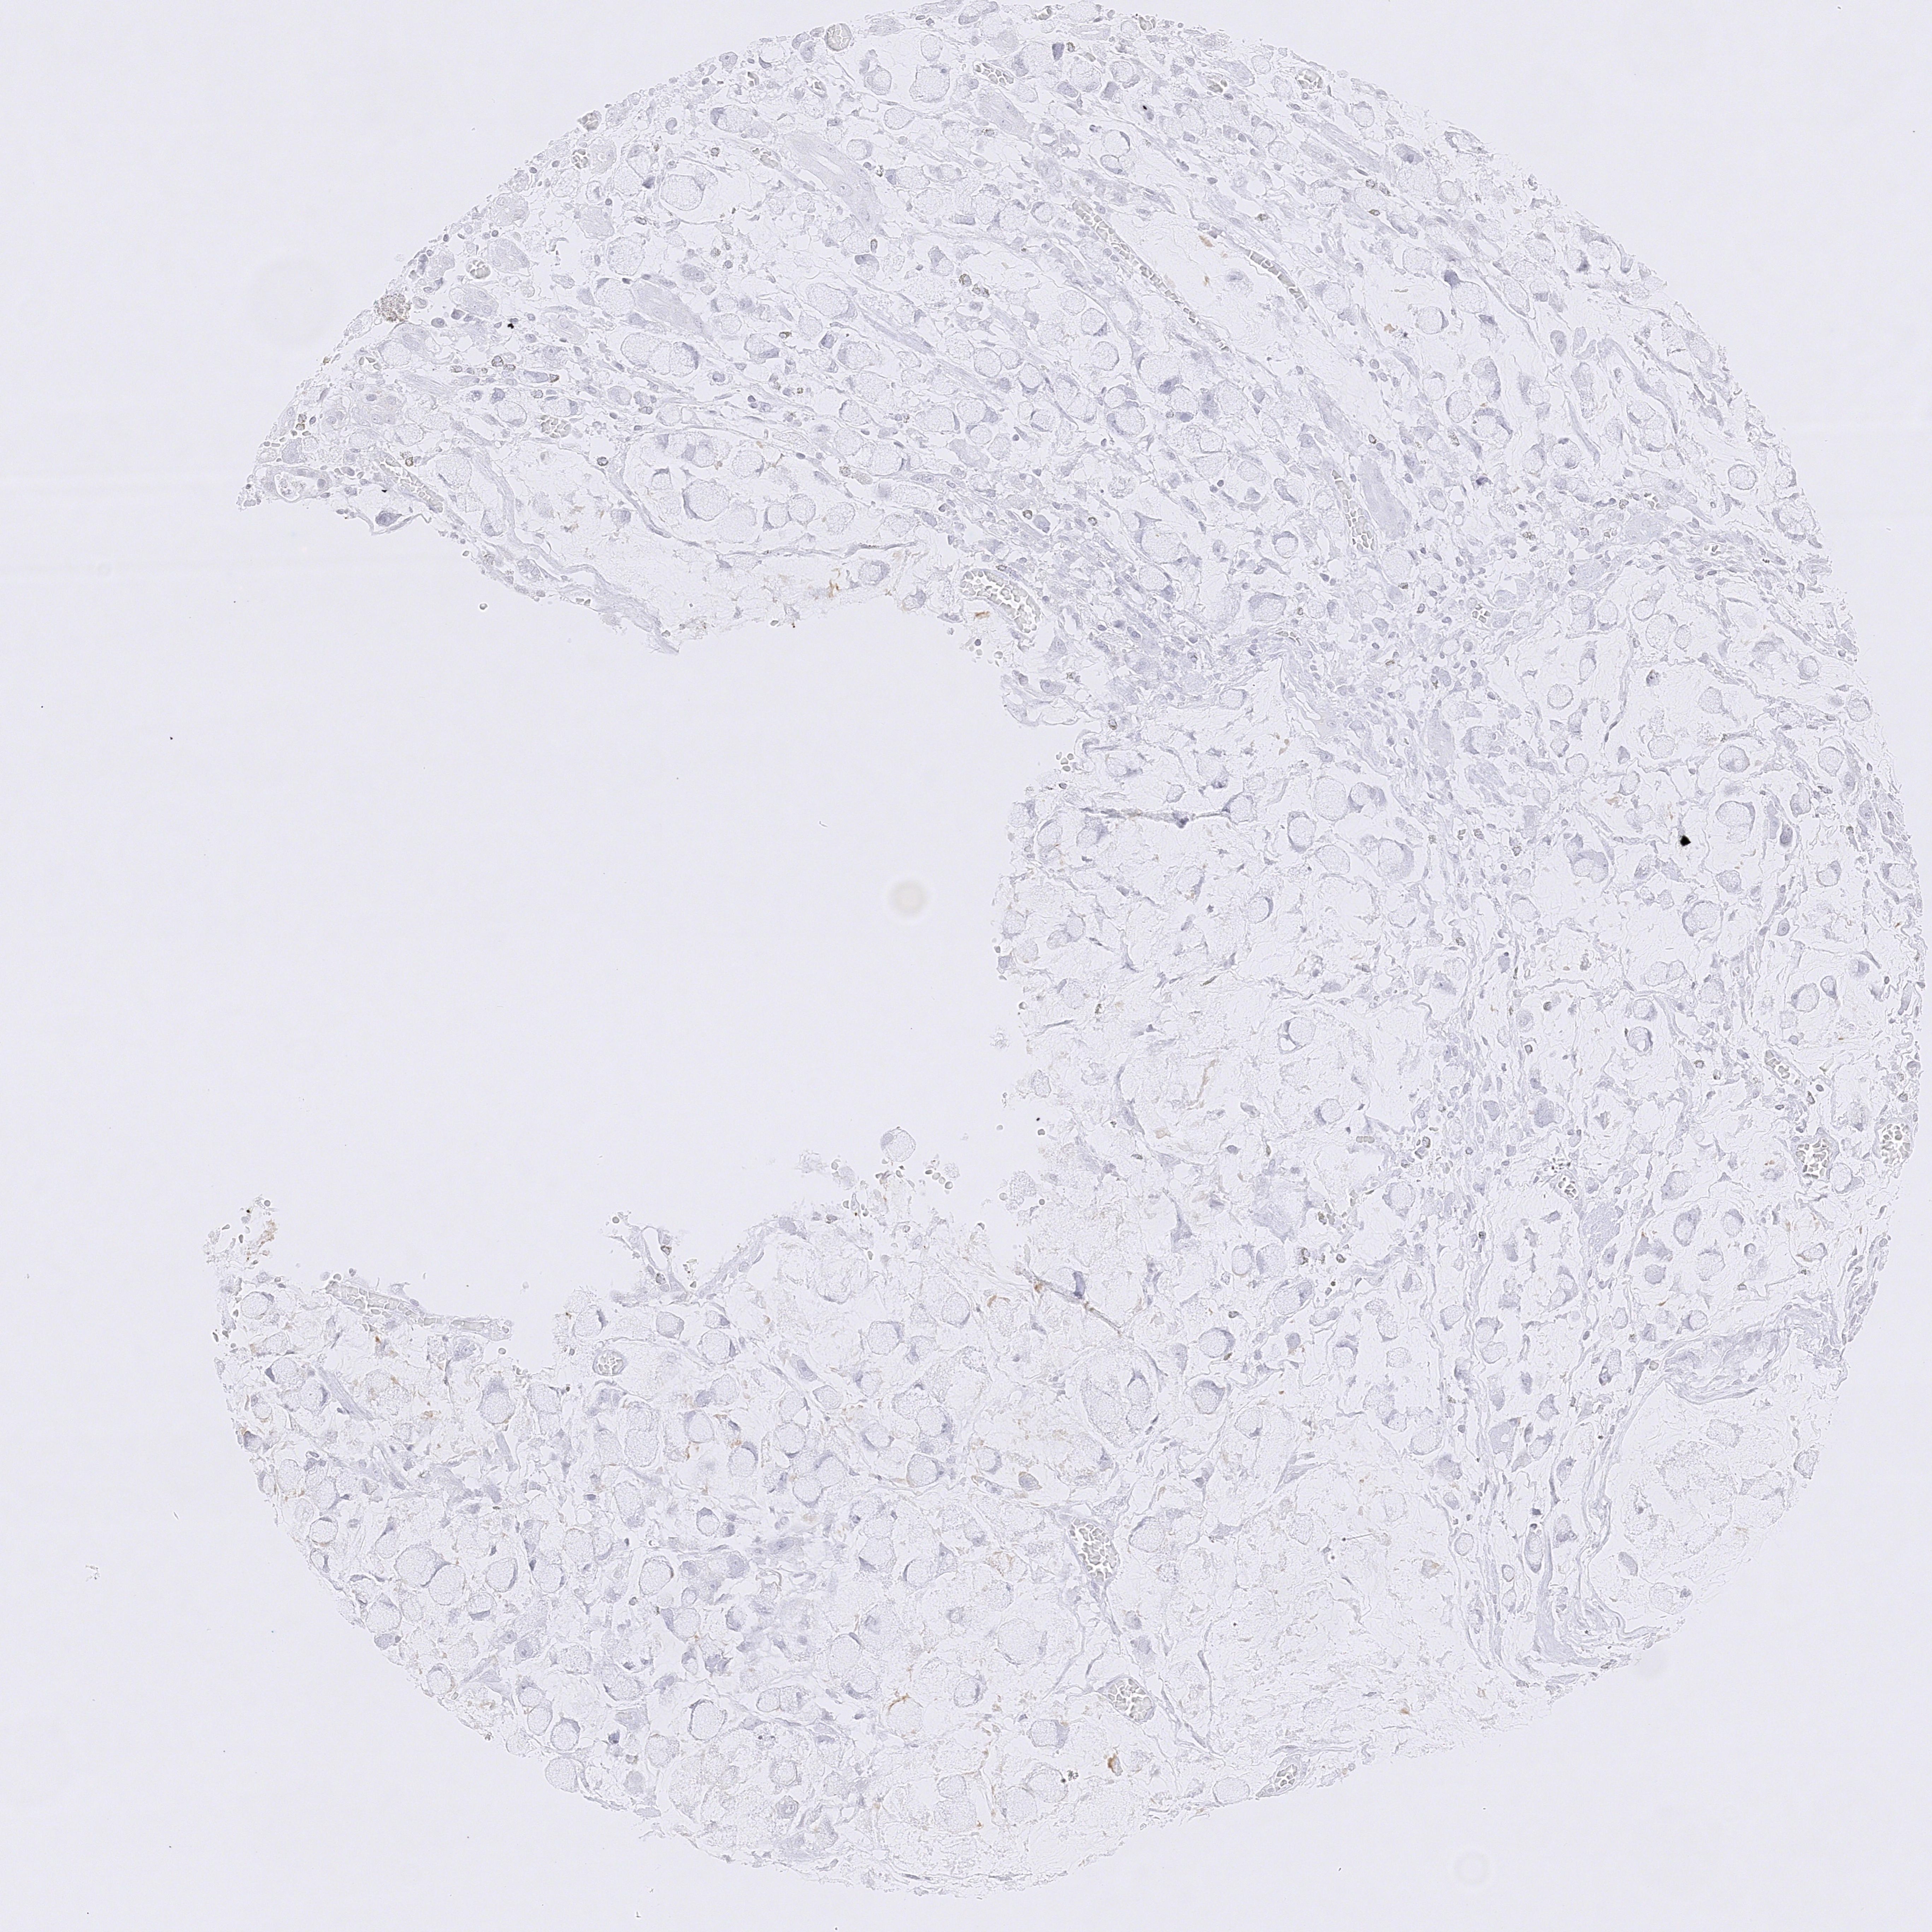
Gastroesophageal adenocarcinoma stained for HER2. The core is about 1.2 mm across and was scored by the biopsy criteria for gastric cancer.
{"her2_score": "0", "interpretation": "negative"}